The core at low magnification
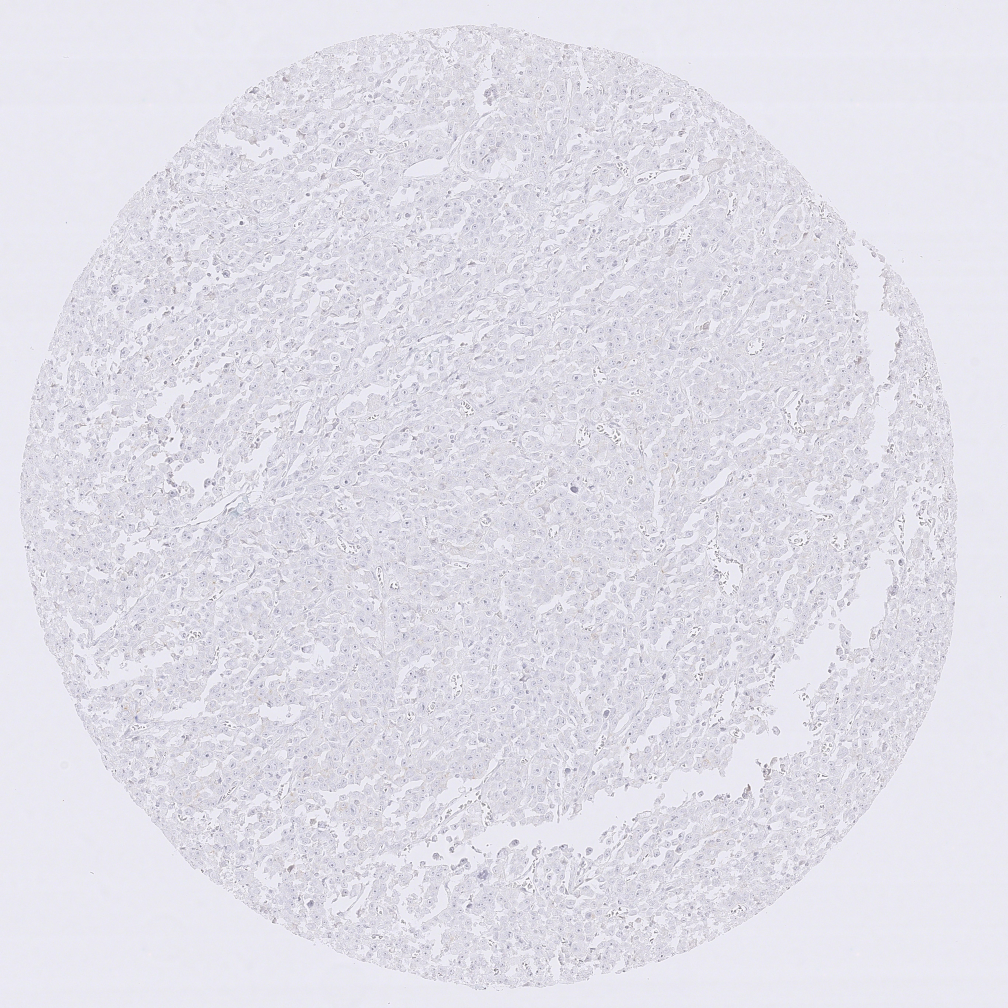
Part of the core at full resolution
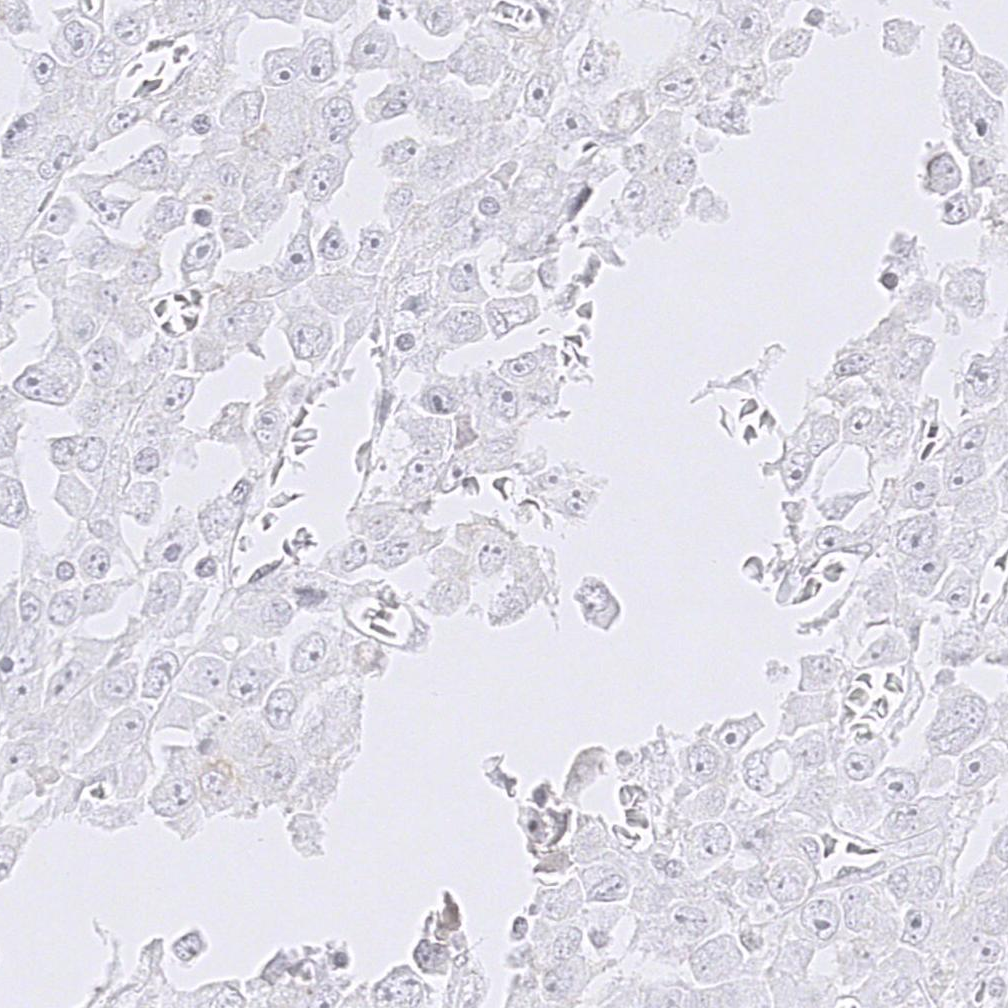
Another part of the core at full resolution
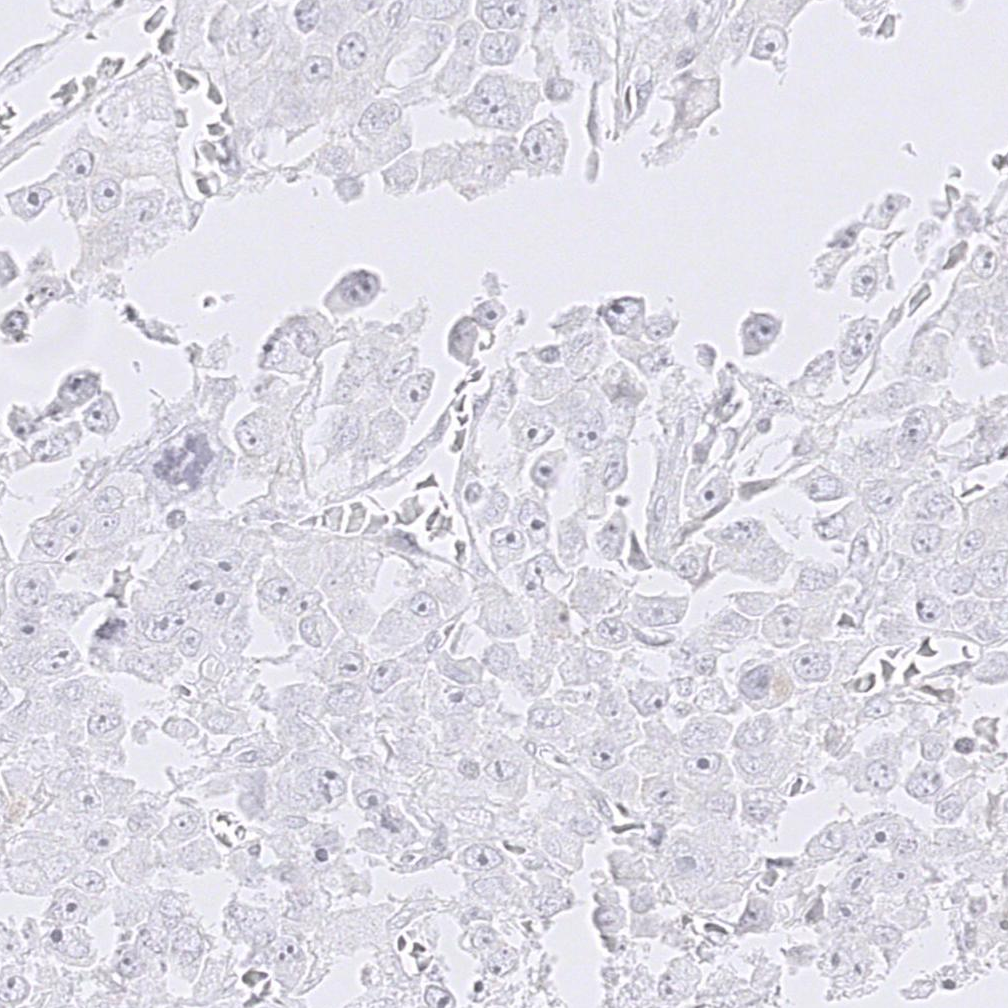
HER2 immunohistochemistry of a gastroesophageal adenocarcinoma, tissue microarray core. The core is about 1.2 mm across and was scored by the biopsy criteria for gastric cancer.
IHC score 0, defined as no group of 5 or more tumor cells with membrane staining. The result is negative.